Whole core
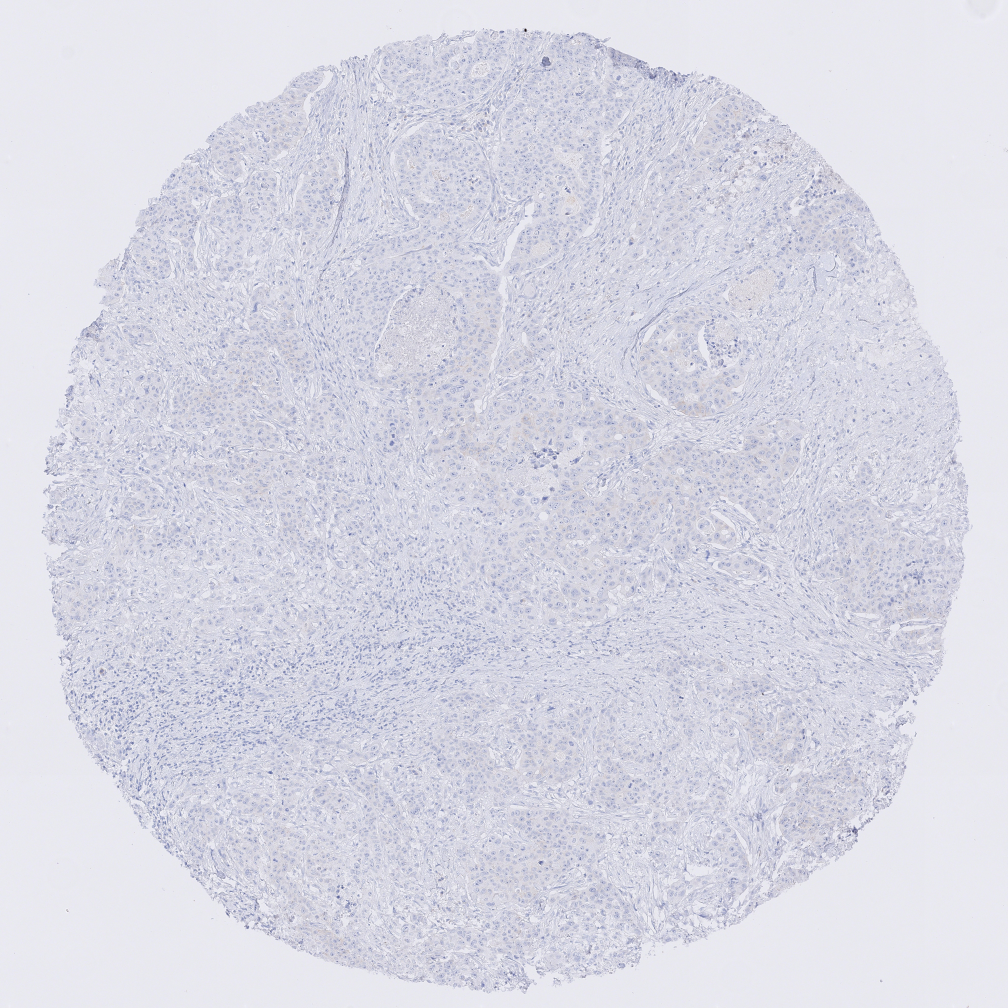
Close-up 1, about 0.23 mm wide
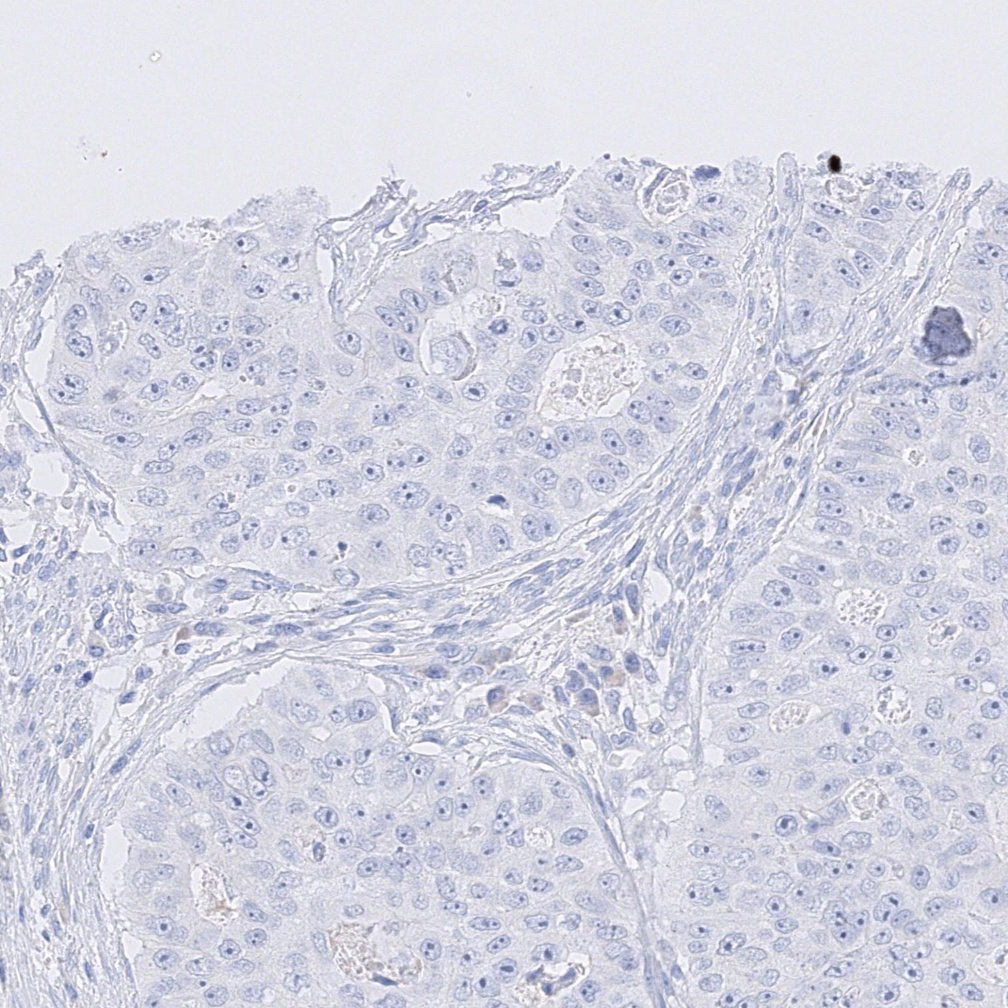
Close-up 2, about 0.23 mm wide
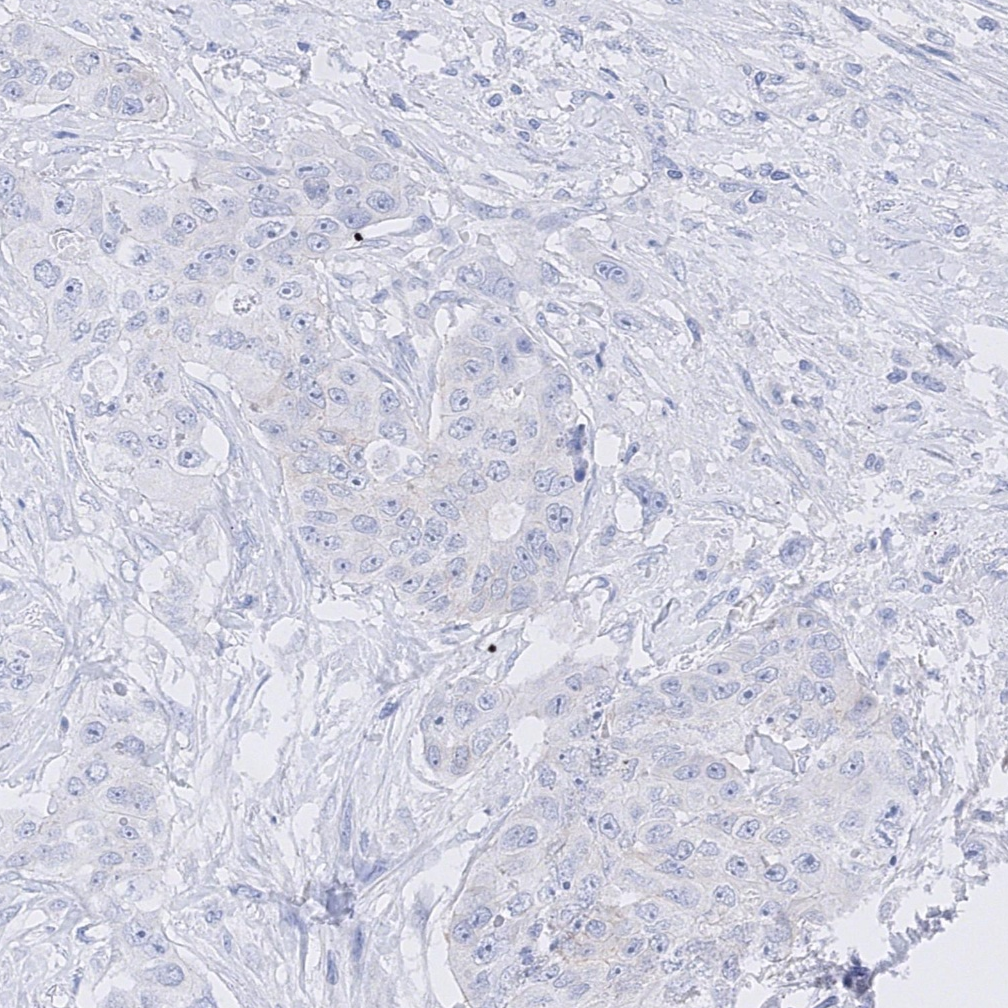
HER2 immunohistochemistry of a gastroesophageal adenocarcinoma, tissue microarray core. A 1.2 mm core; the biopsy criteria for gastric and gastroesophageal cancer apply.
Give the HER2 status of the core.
HER2 status: negative.